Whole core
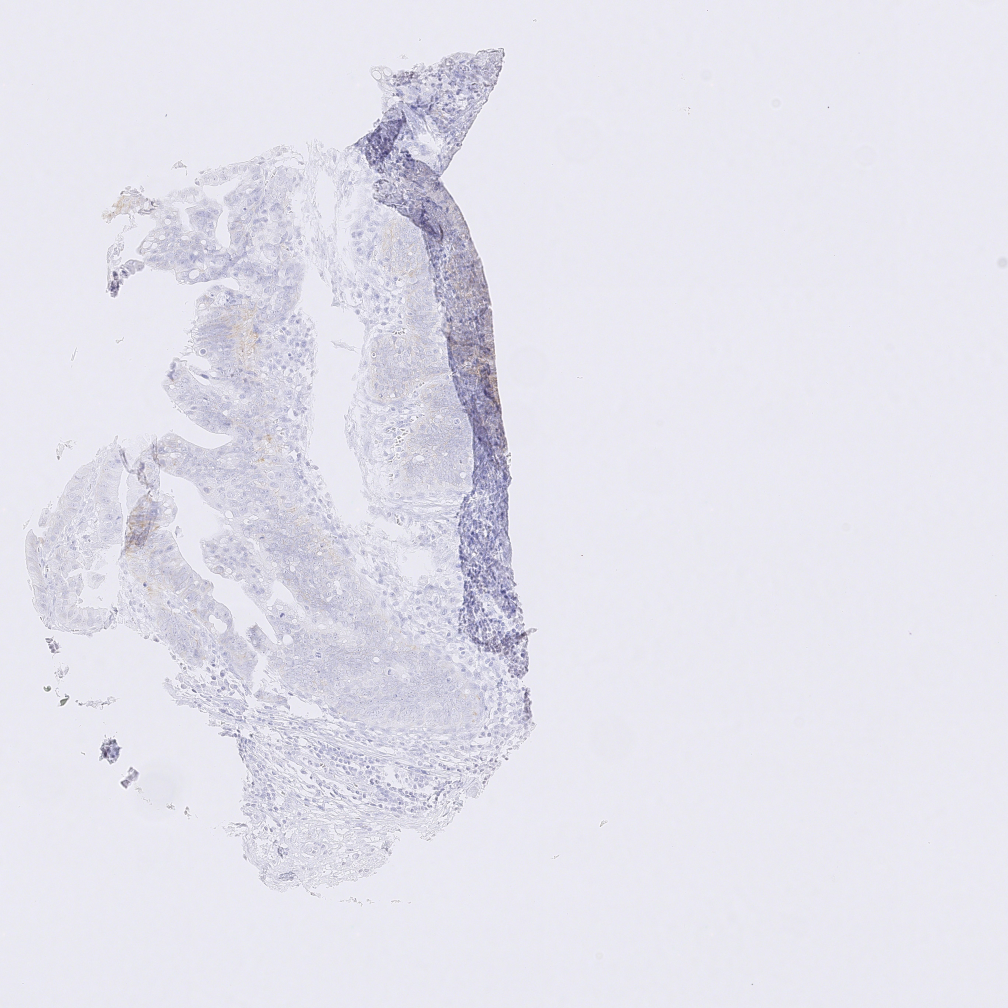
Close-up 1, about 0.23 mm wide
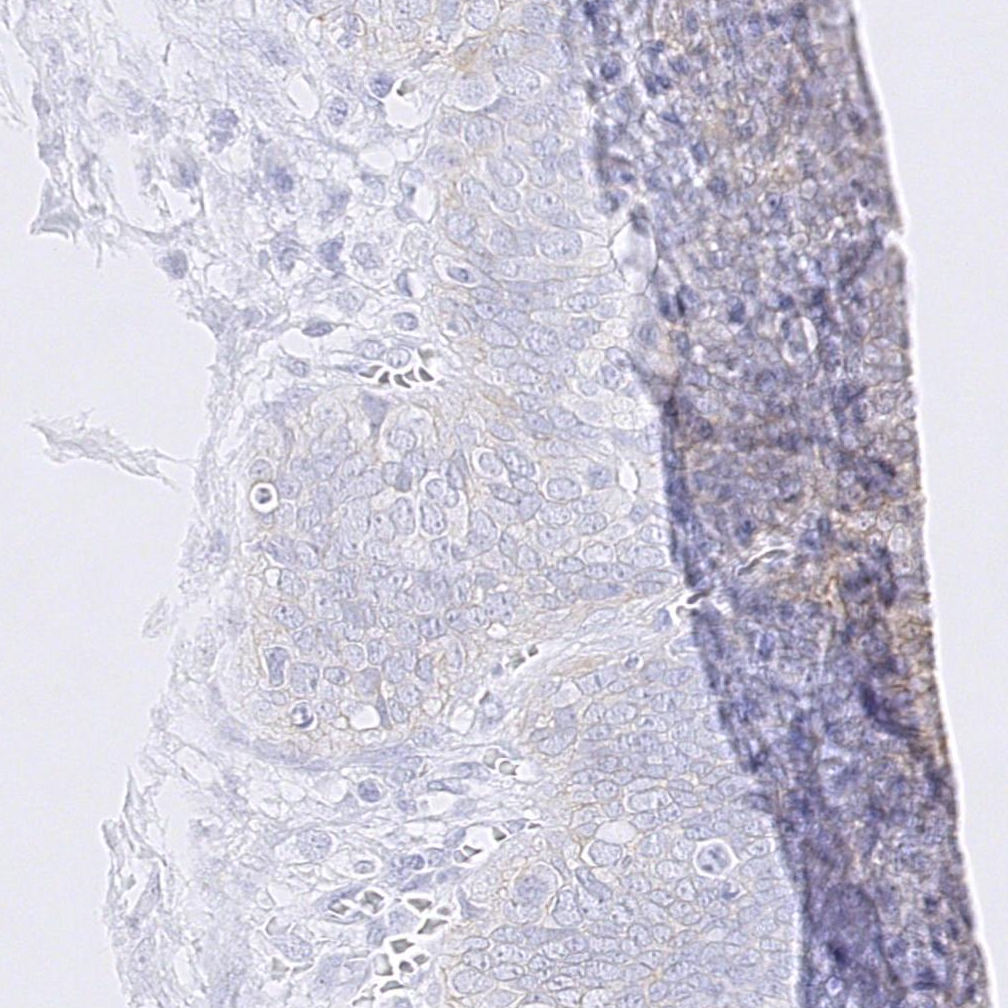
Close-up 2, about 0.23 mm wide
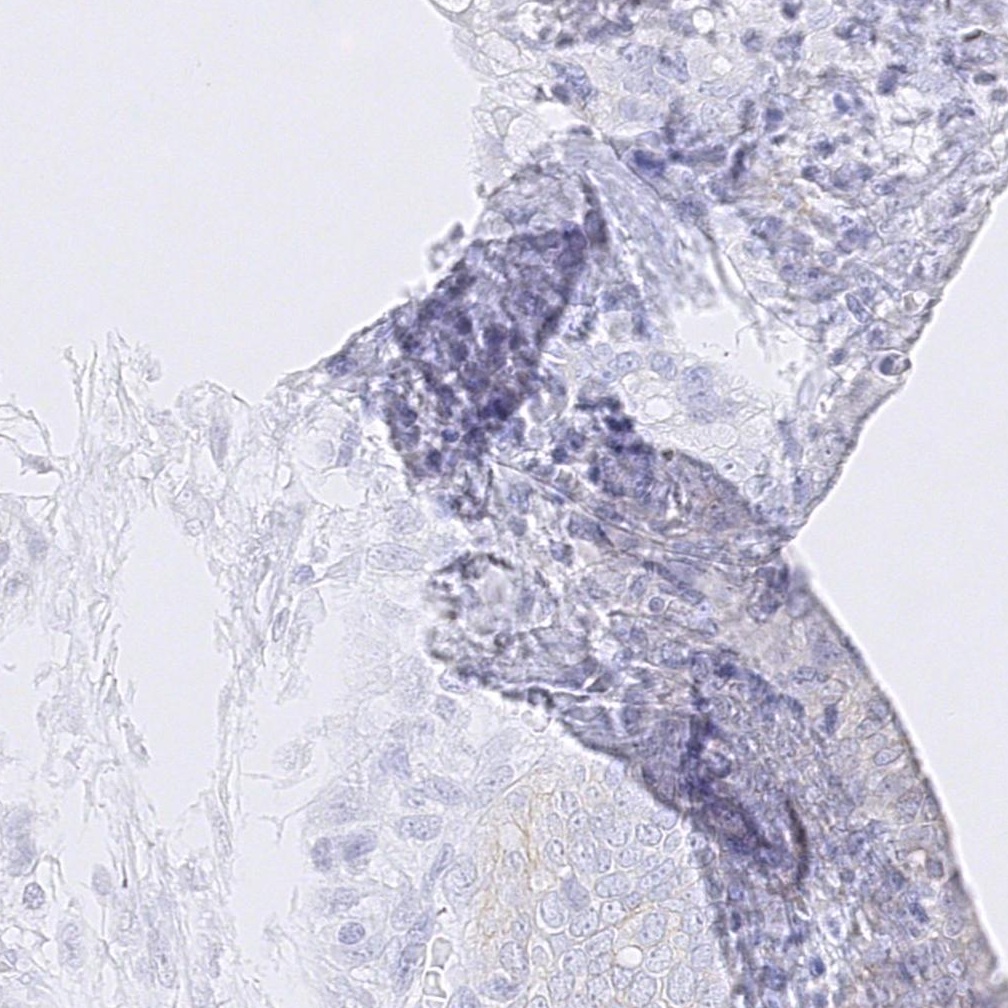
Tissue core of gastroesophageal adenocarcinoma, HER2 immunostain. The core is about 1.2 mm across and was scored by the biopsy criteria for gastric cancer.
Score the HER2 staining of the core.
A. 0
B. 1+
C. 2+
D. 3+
A. 0